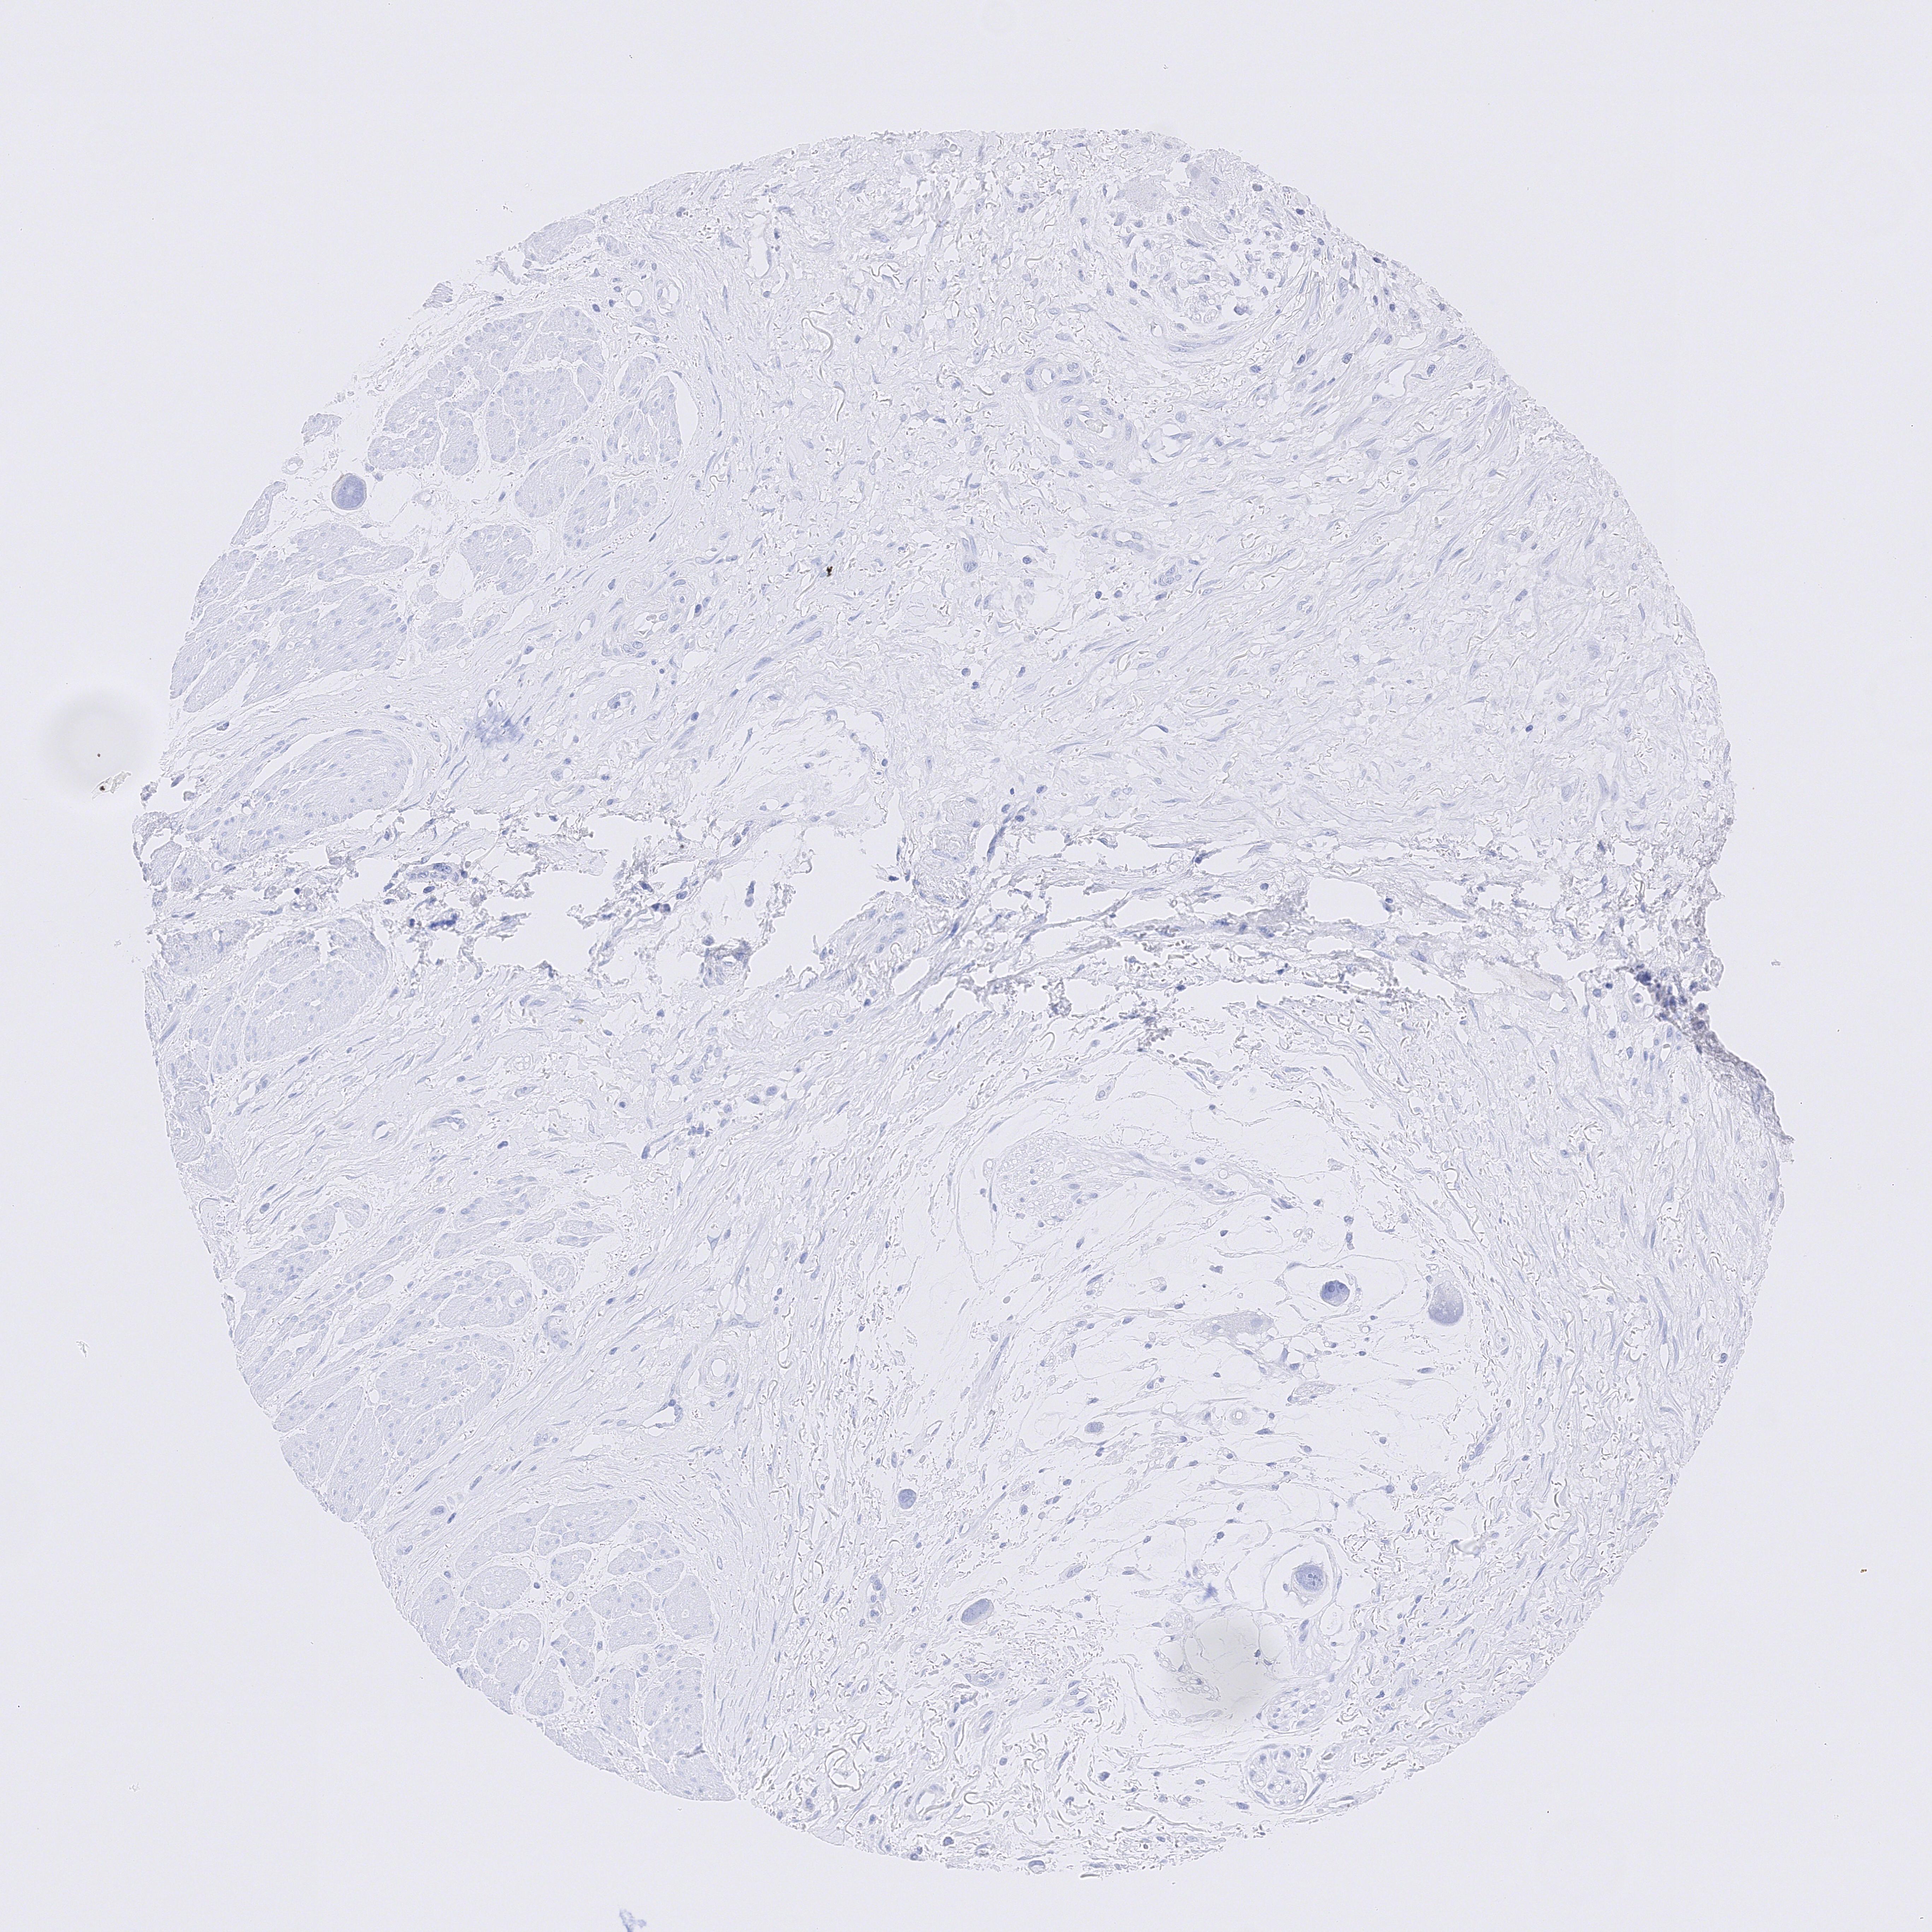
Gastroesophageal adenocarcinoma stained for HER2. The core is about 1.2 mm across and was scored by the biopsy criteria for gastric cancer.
HER2 score: 0, negative. This score means no membrane staining, or staining in fewer than 5 tumor cells.